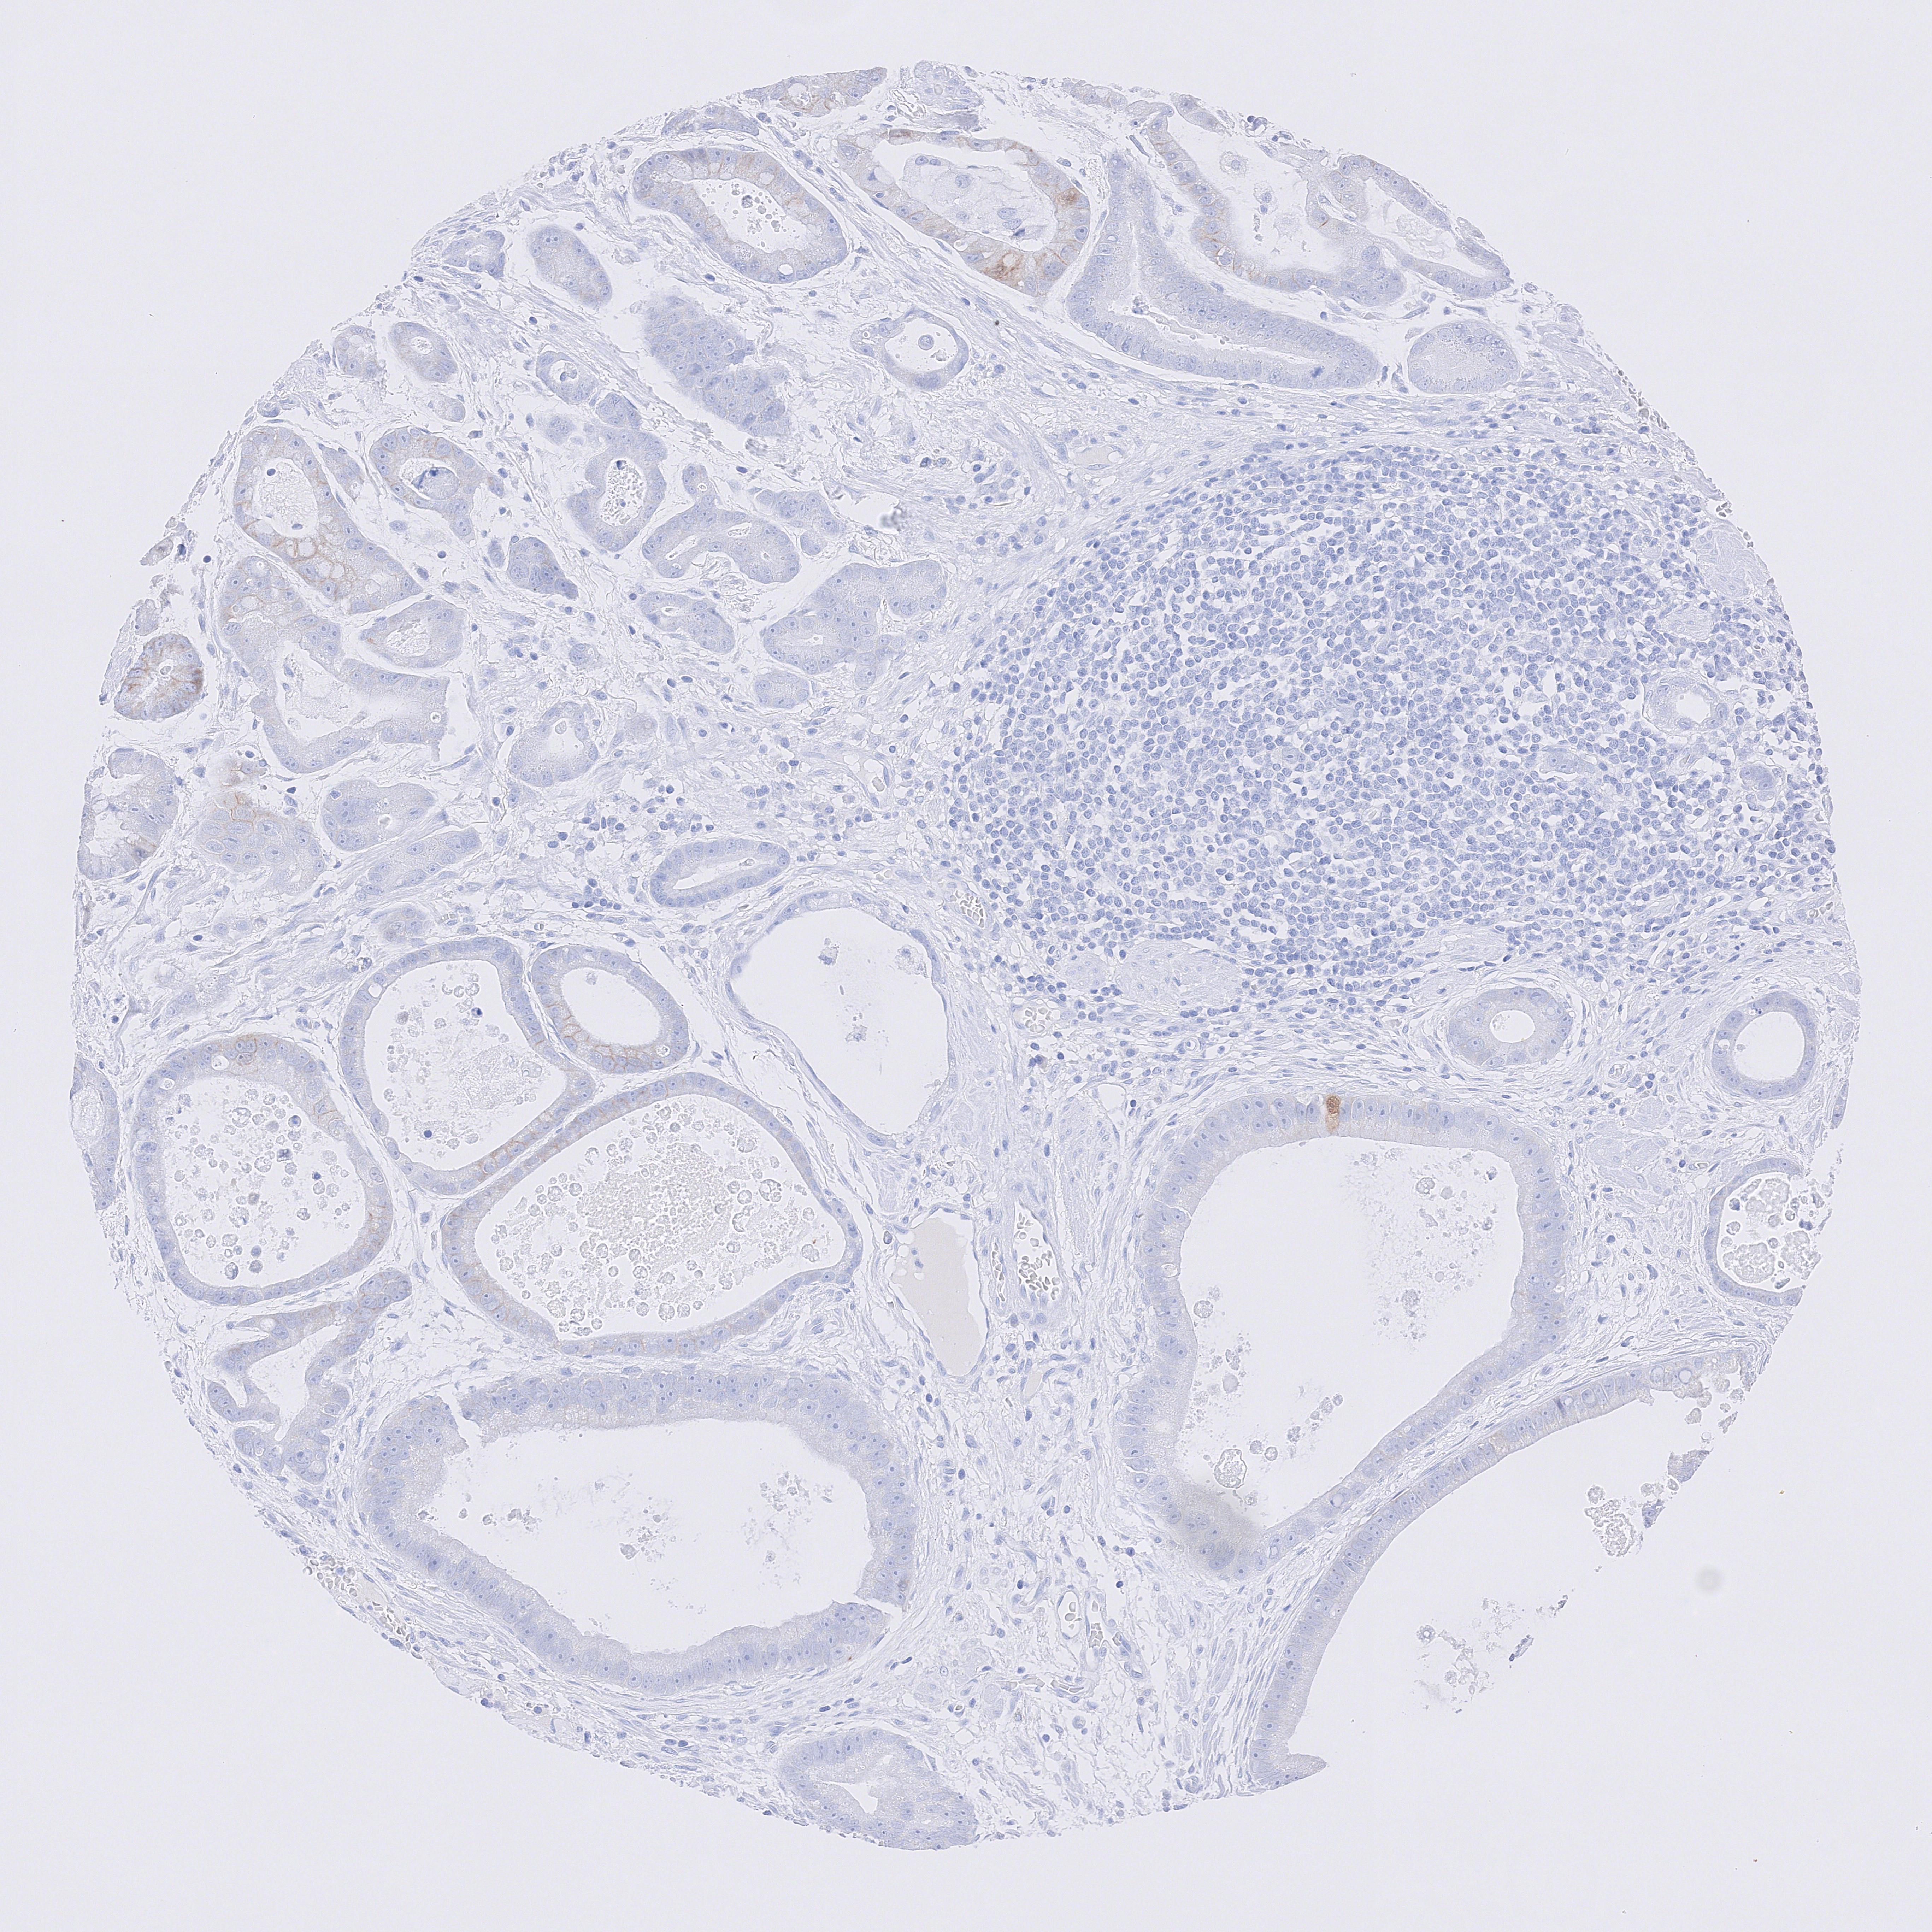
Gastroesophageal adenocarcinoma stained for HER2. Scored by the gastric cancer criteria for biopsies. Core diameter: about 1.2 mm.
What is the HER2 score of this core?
Negative for HER2 by immunohistochemistry (score 0).